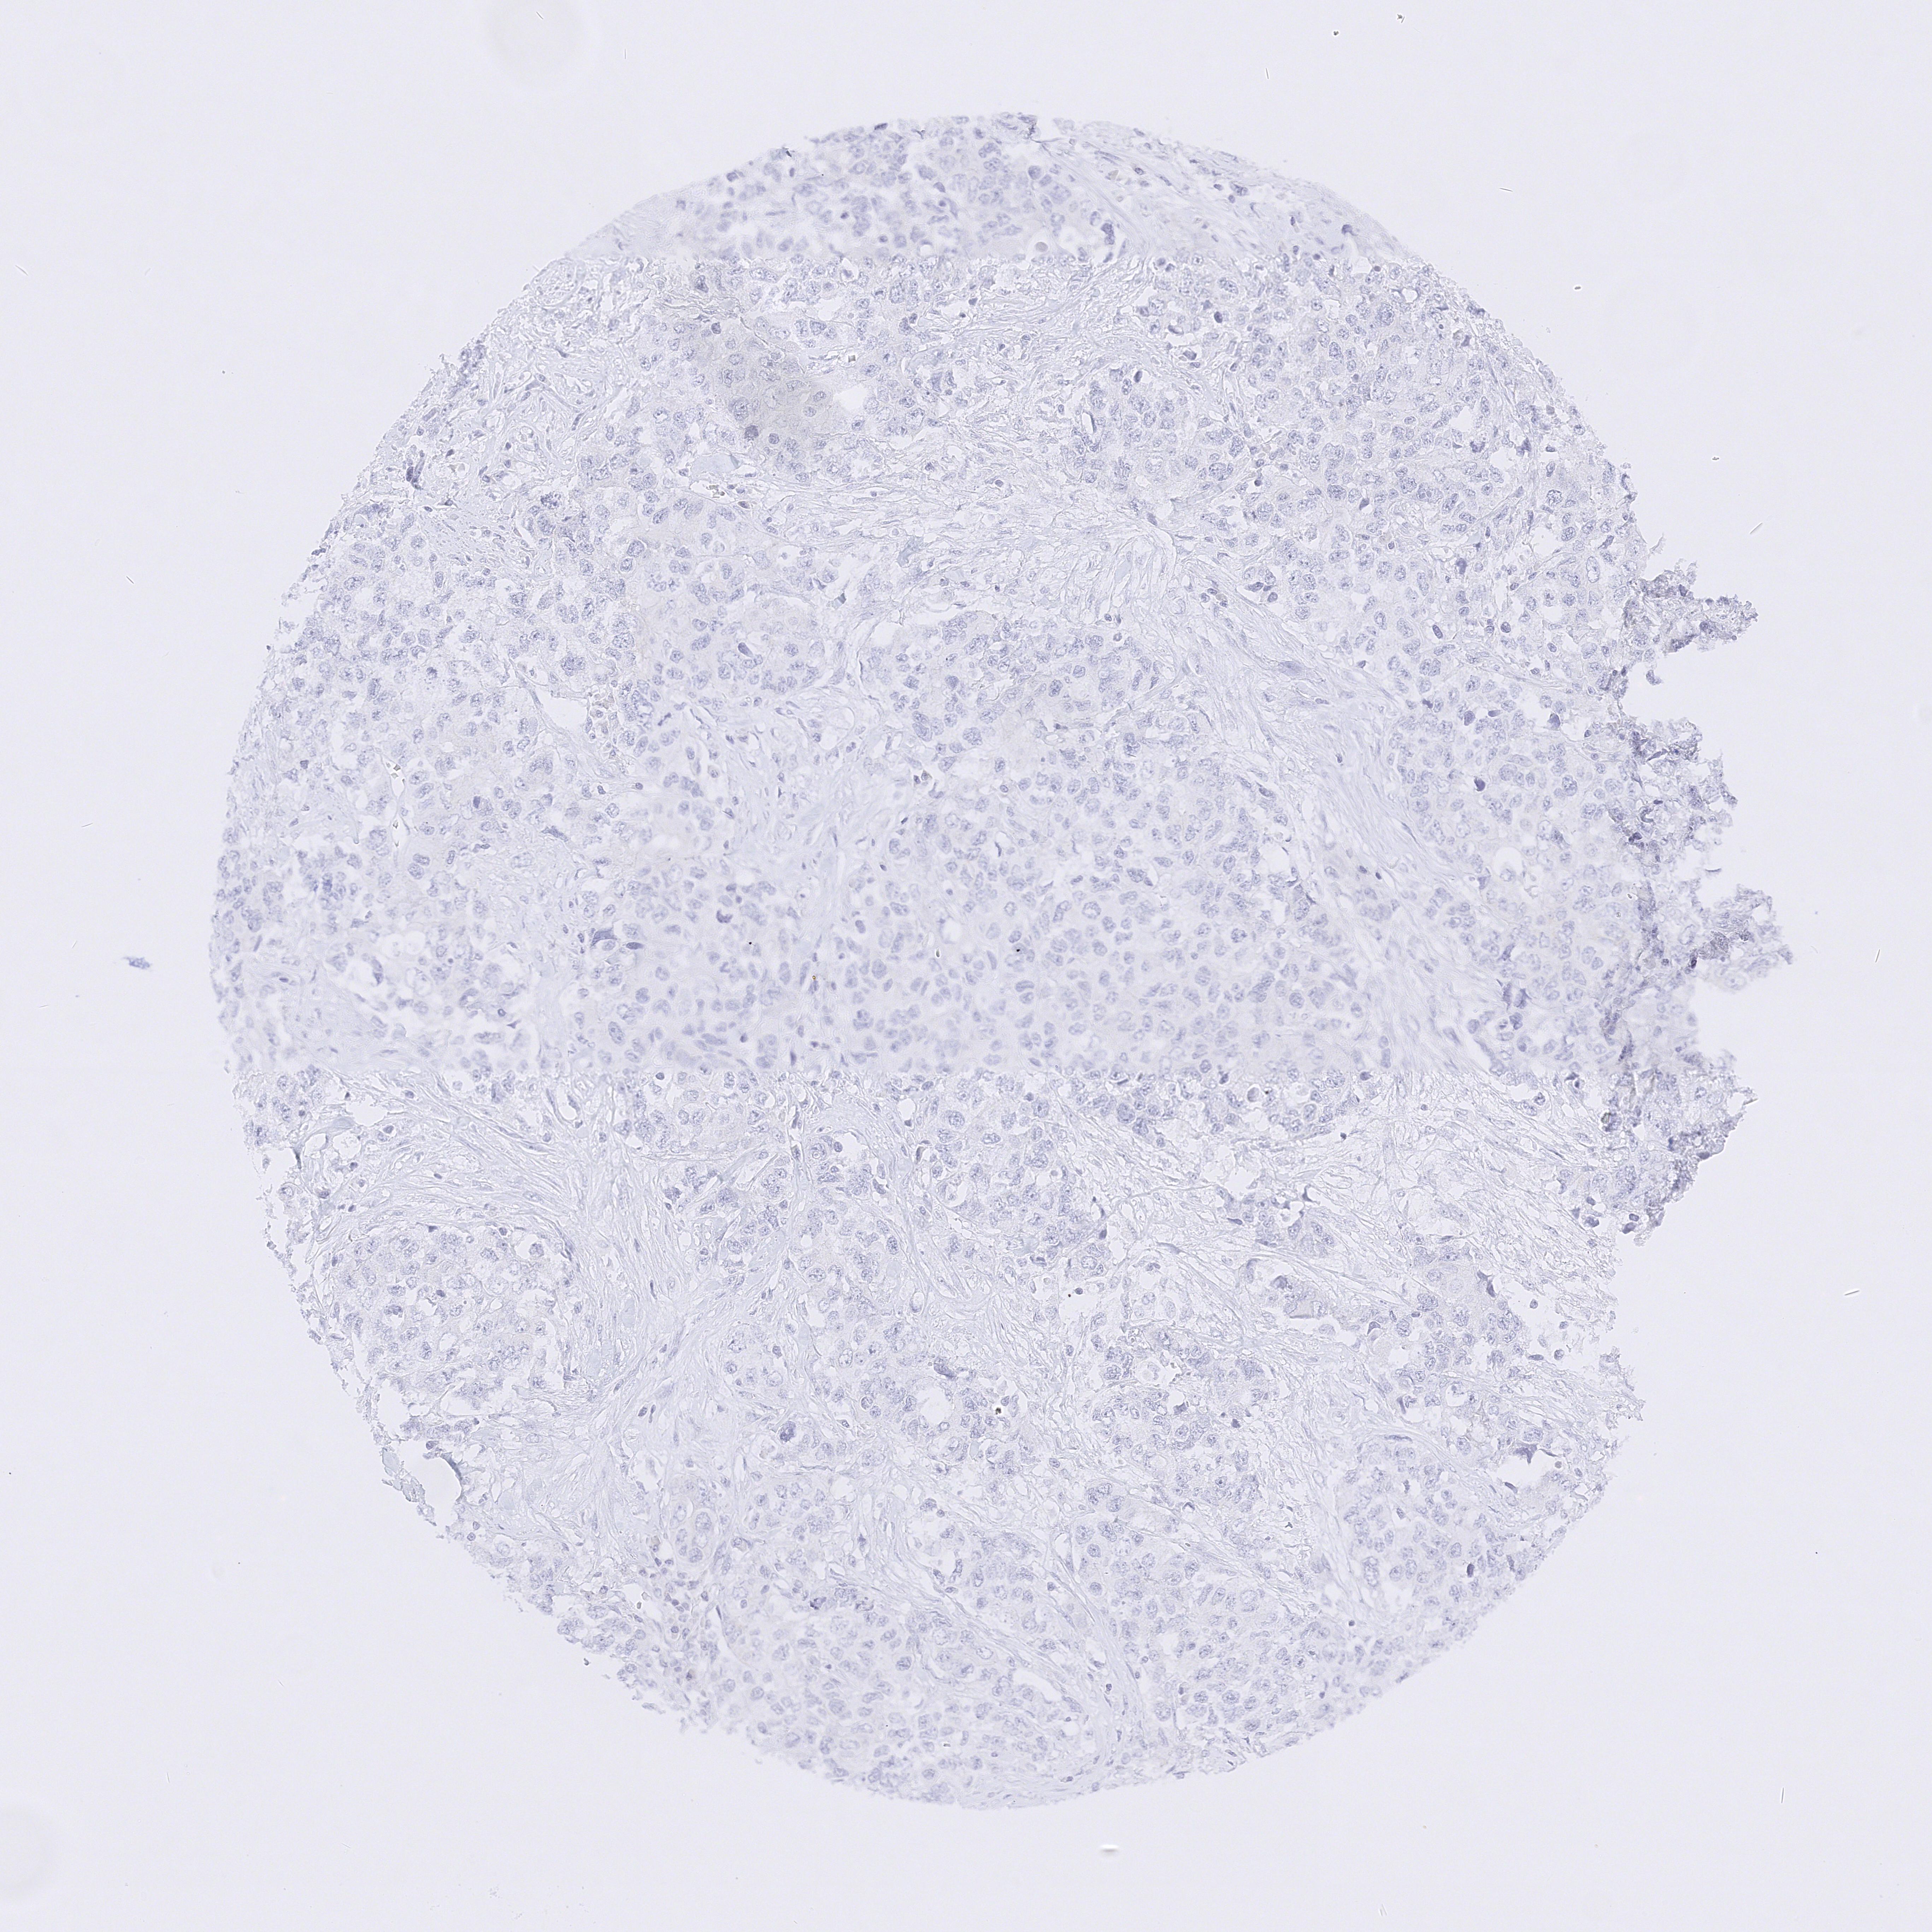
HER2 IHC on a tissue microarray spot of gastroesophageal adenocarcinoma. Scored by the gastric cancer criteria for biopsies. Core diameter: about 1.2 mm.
Negative for HER2 by immunohistochemistry (score 0).